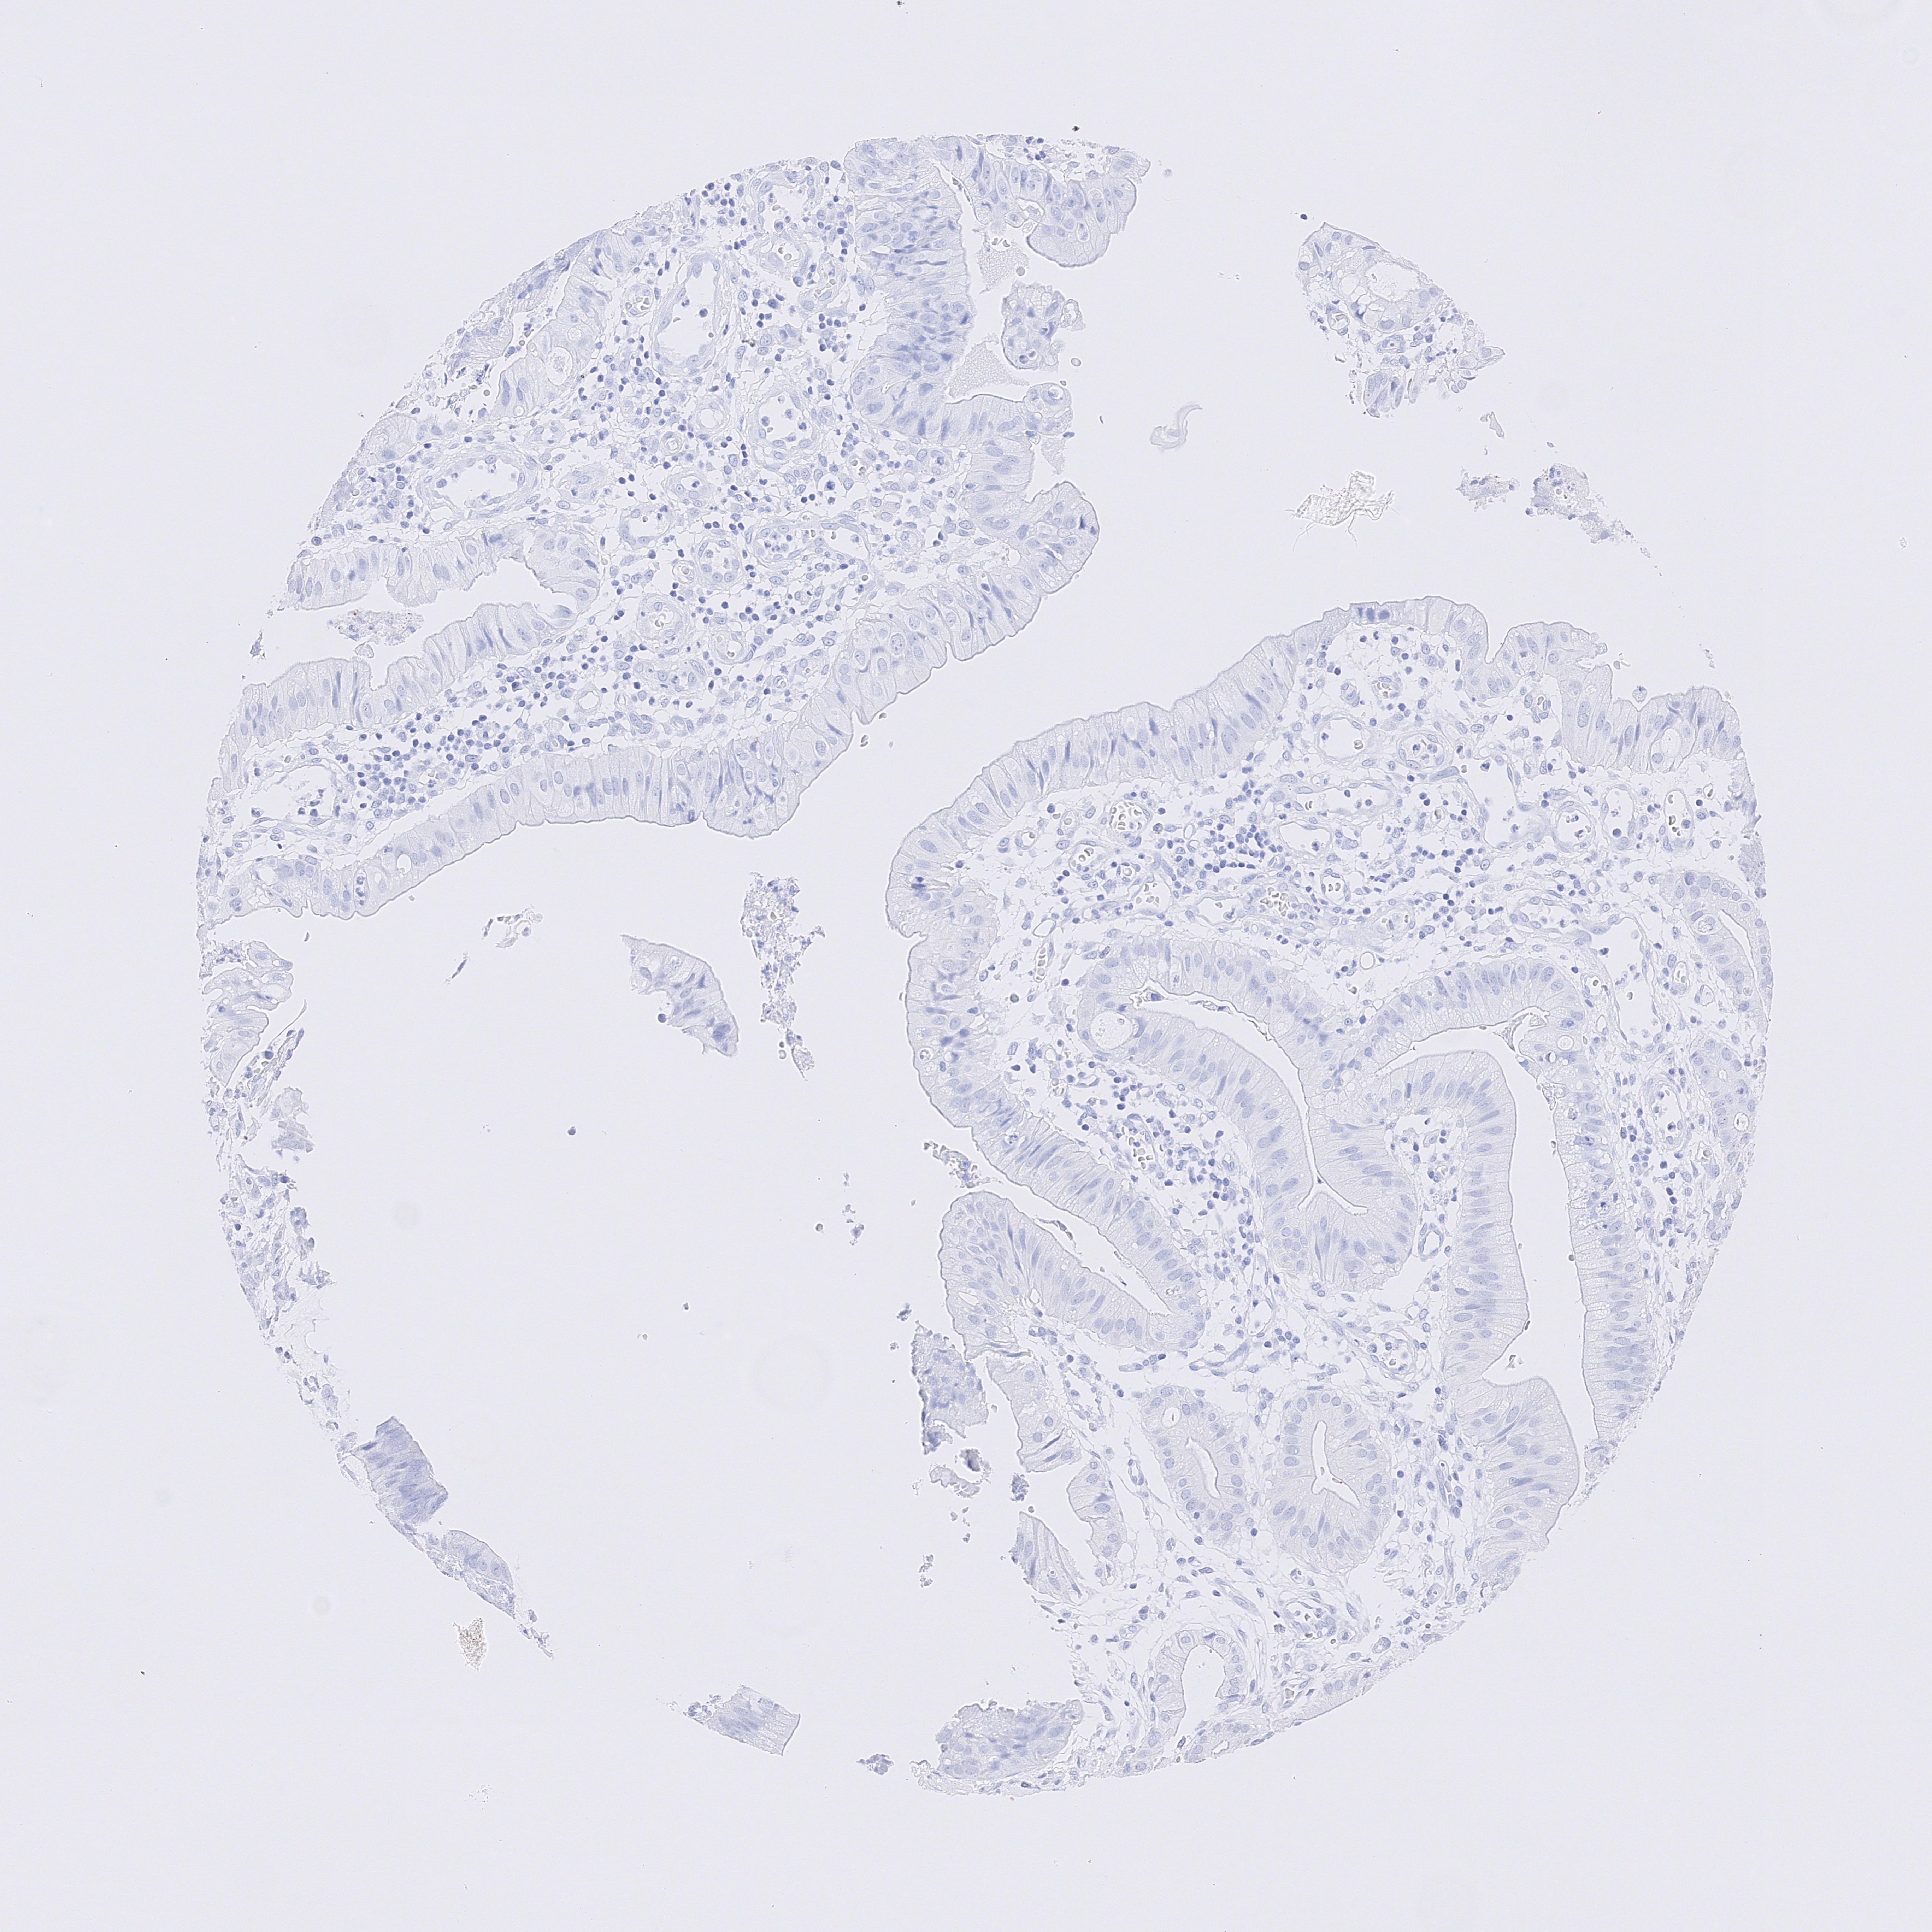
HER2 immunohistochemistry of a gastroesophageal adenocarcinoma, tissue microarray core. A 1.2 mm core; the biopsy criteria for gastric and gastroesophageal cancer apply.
HER2 IHC score: 0, negative. This score means no membrane staining, or staining in fewer than 5 tumor cells.